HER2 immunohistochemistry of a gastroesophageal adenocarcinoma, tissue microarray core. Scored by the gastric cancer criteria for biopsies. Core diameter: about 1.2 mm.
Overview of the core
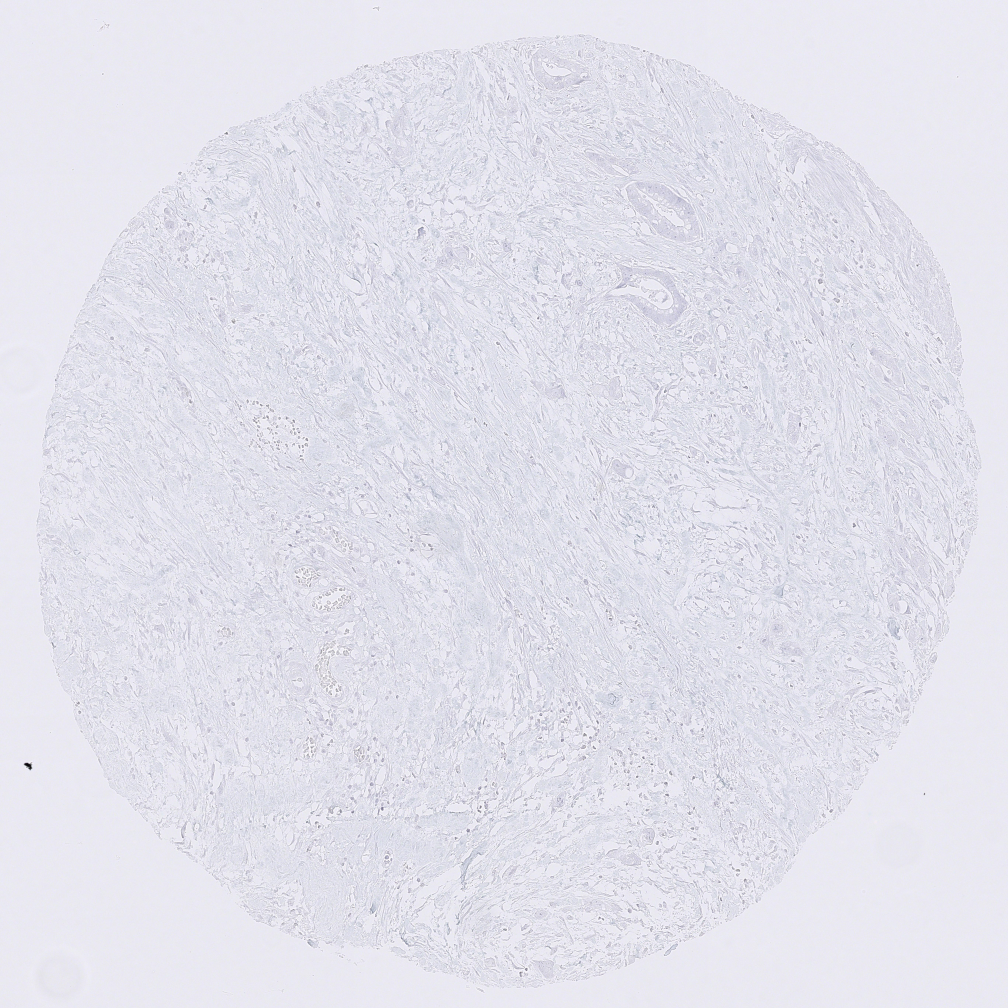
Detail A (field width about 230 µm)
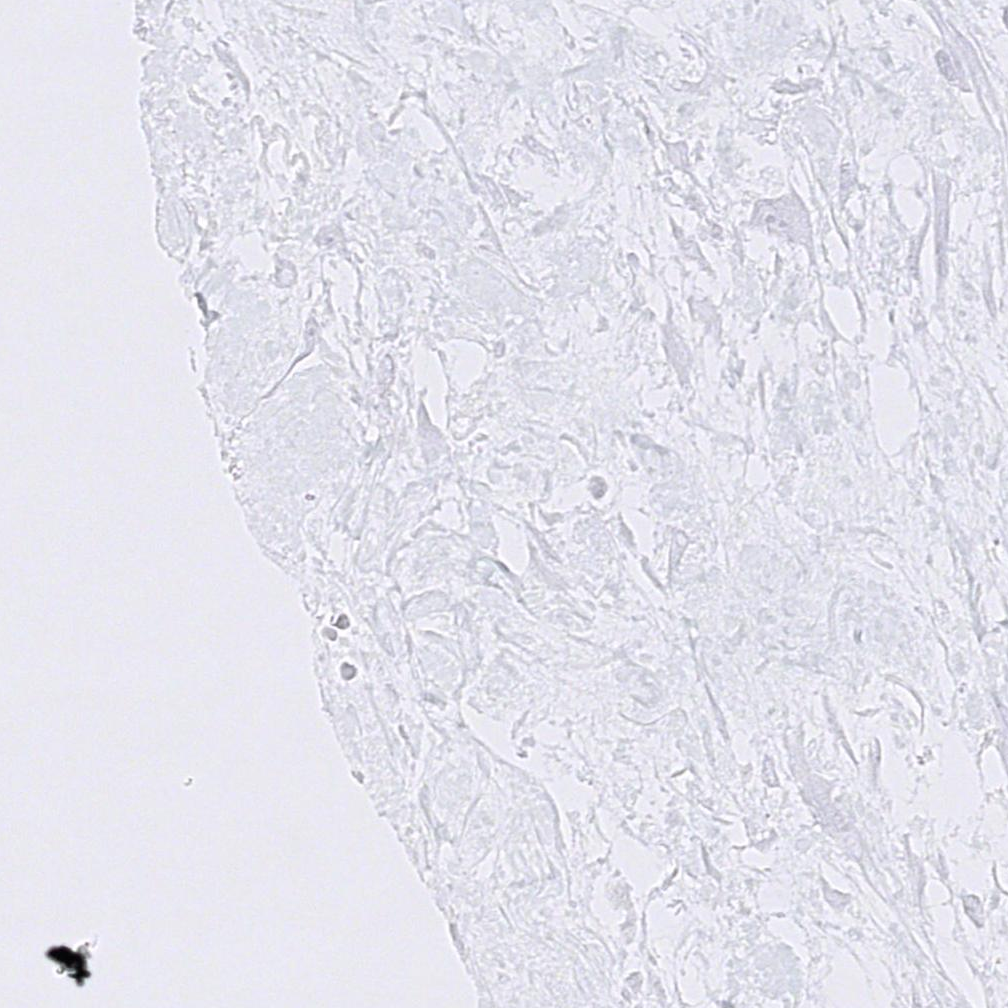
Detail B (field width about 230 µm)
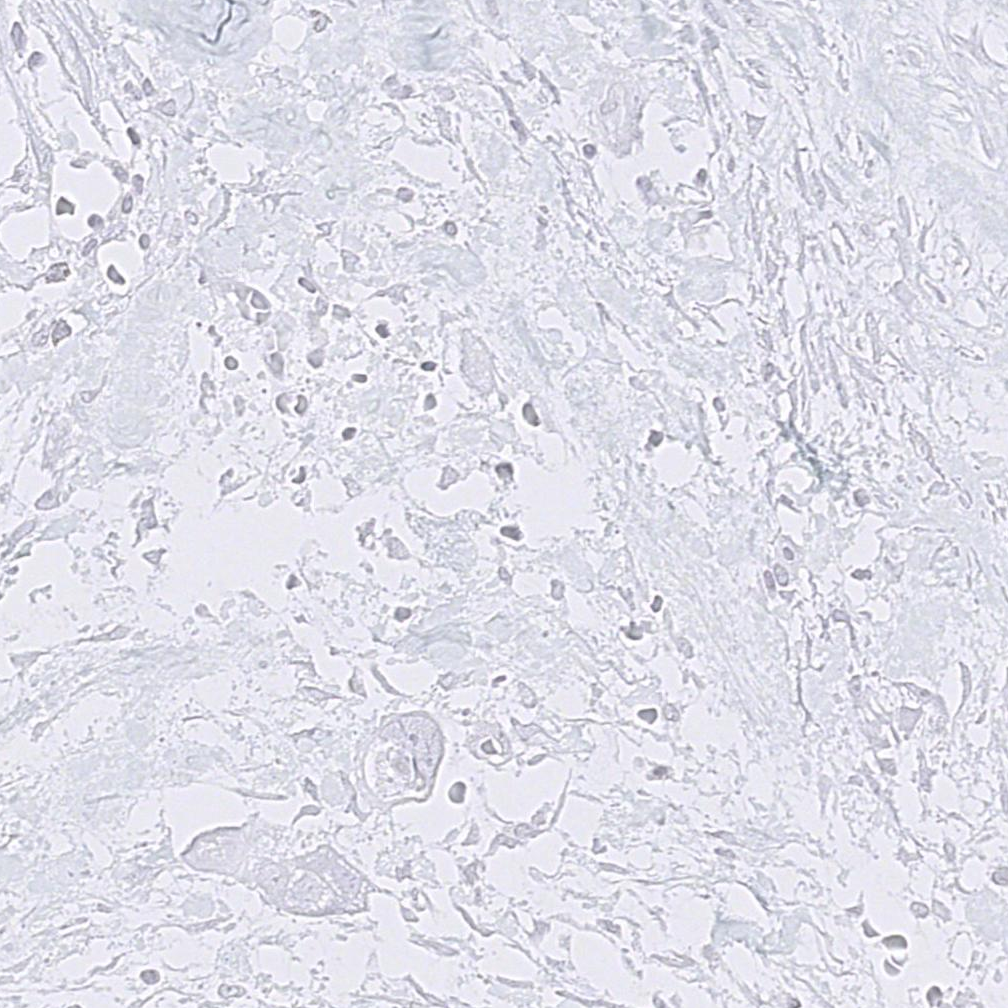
HER2 score: 0
Interpretation: negative